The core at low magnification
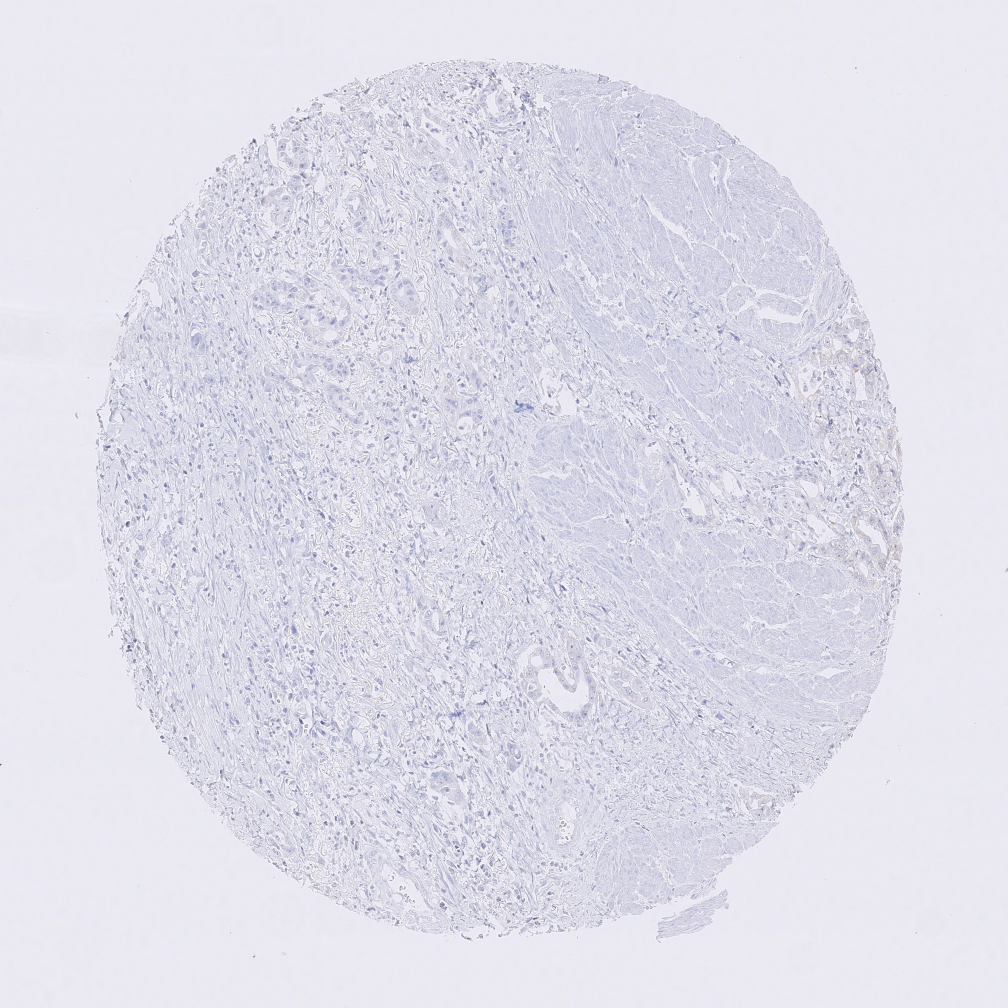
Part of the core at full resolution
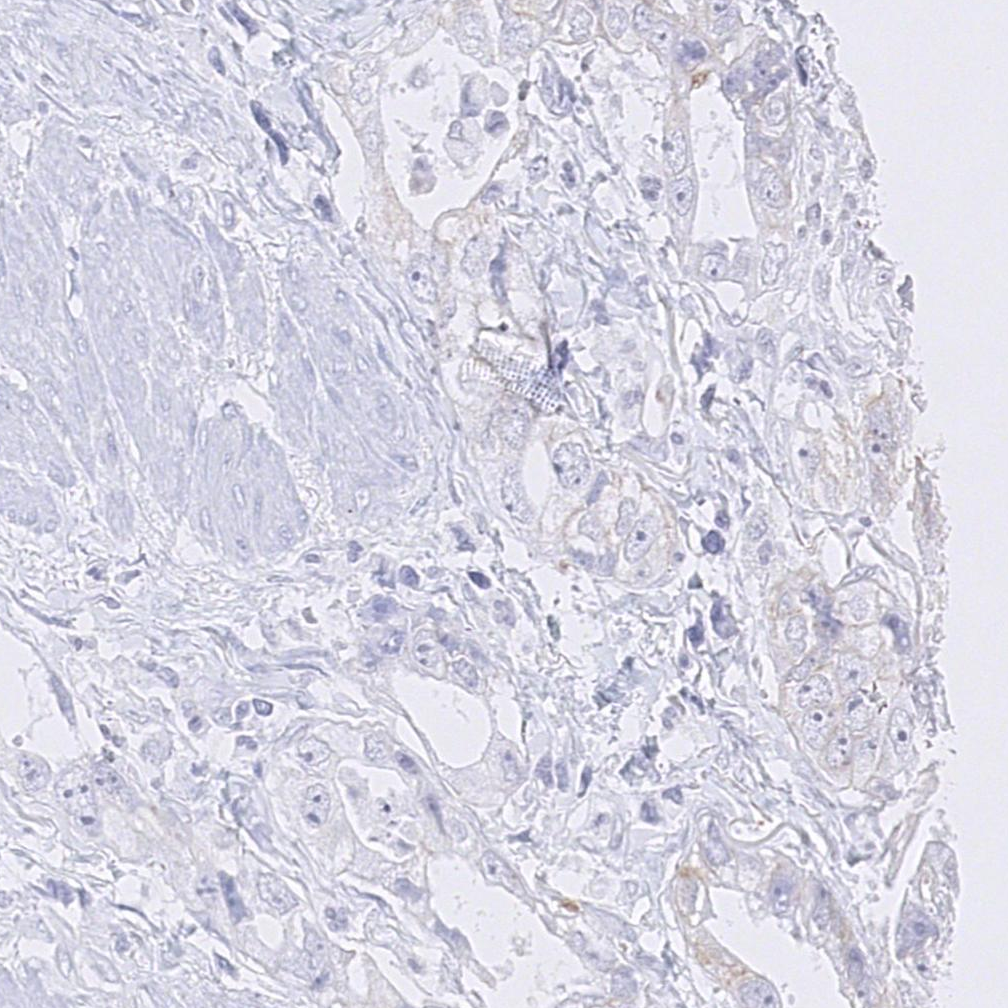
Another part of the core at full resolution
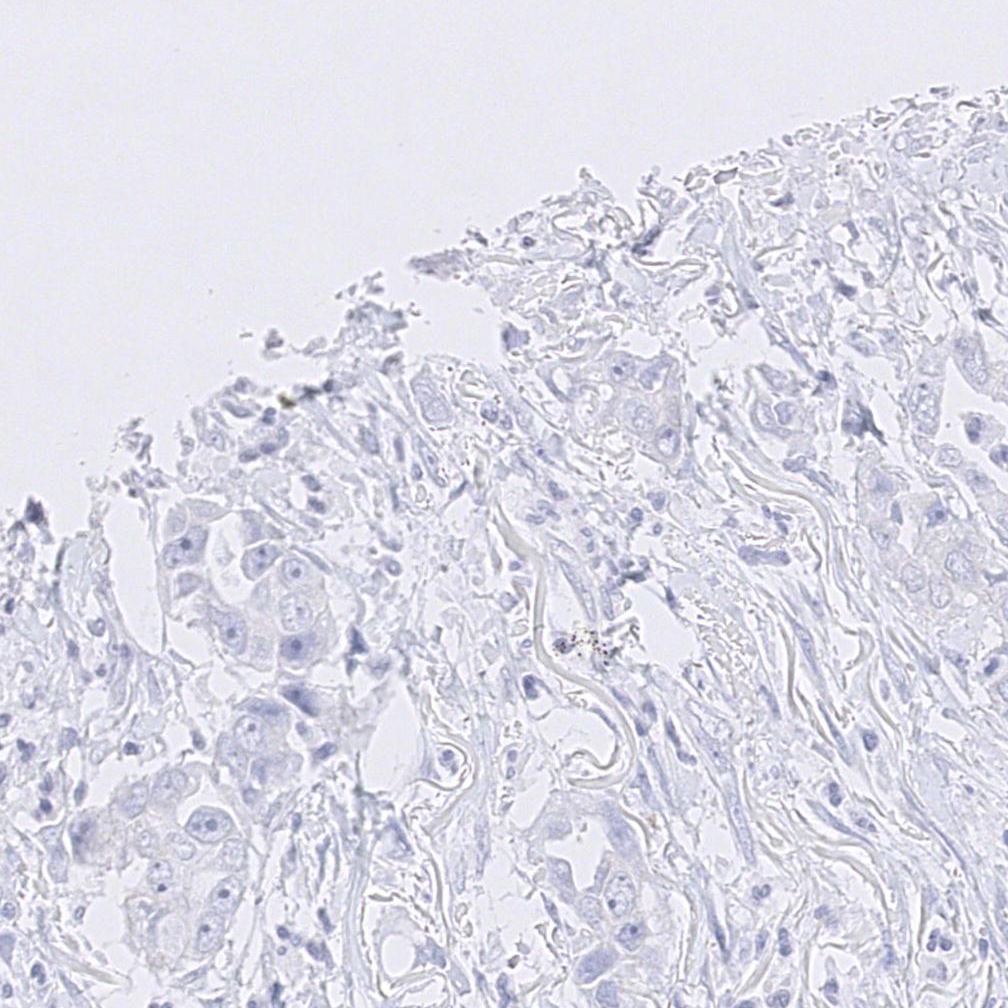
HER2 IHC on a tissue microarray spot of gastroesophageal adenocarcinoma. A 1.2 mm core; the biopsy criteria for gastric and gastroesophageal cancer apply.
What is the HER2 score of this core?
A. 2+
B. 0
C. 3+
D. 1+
B. 0